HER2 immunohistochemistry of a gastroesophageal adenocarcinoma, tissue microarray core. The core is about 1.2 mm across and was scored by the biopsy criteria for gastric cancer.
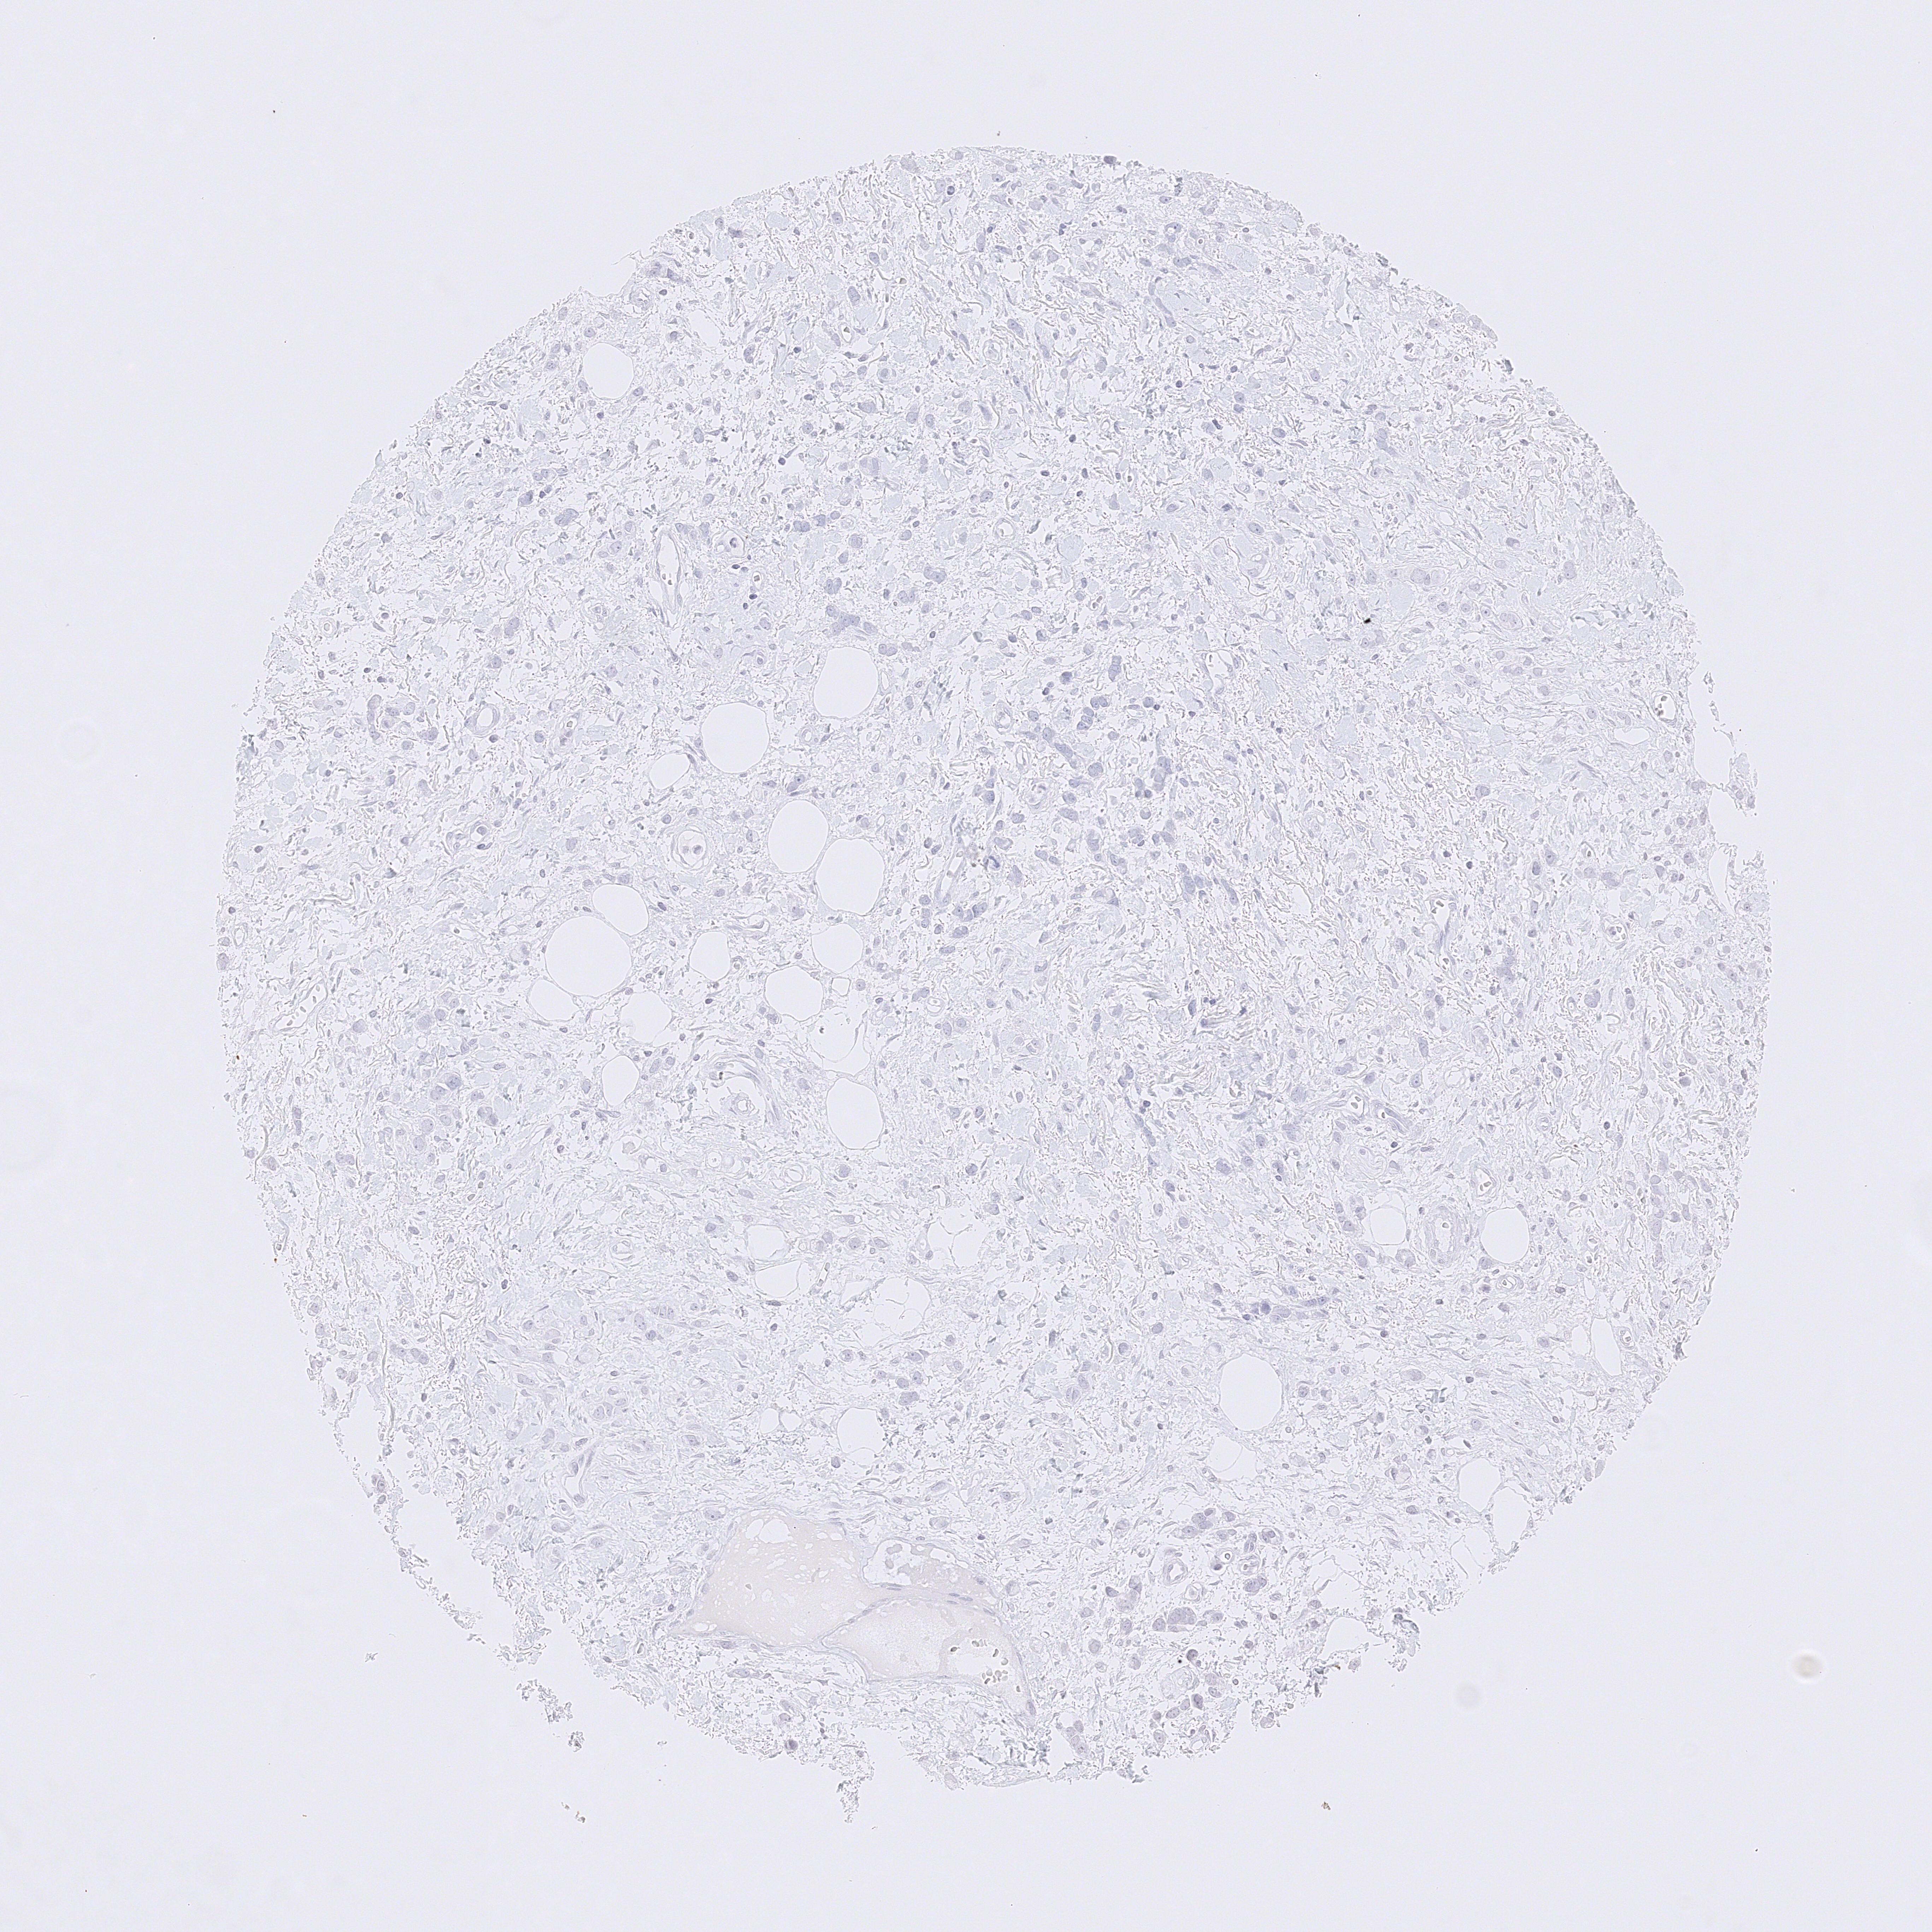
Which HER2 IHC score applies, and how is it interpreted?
IHC score: 0 (negative).